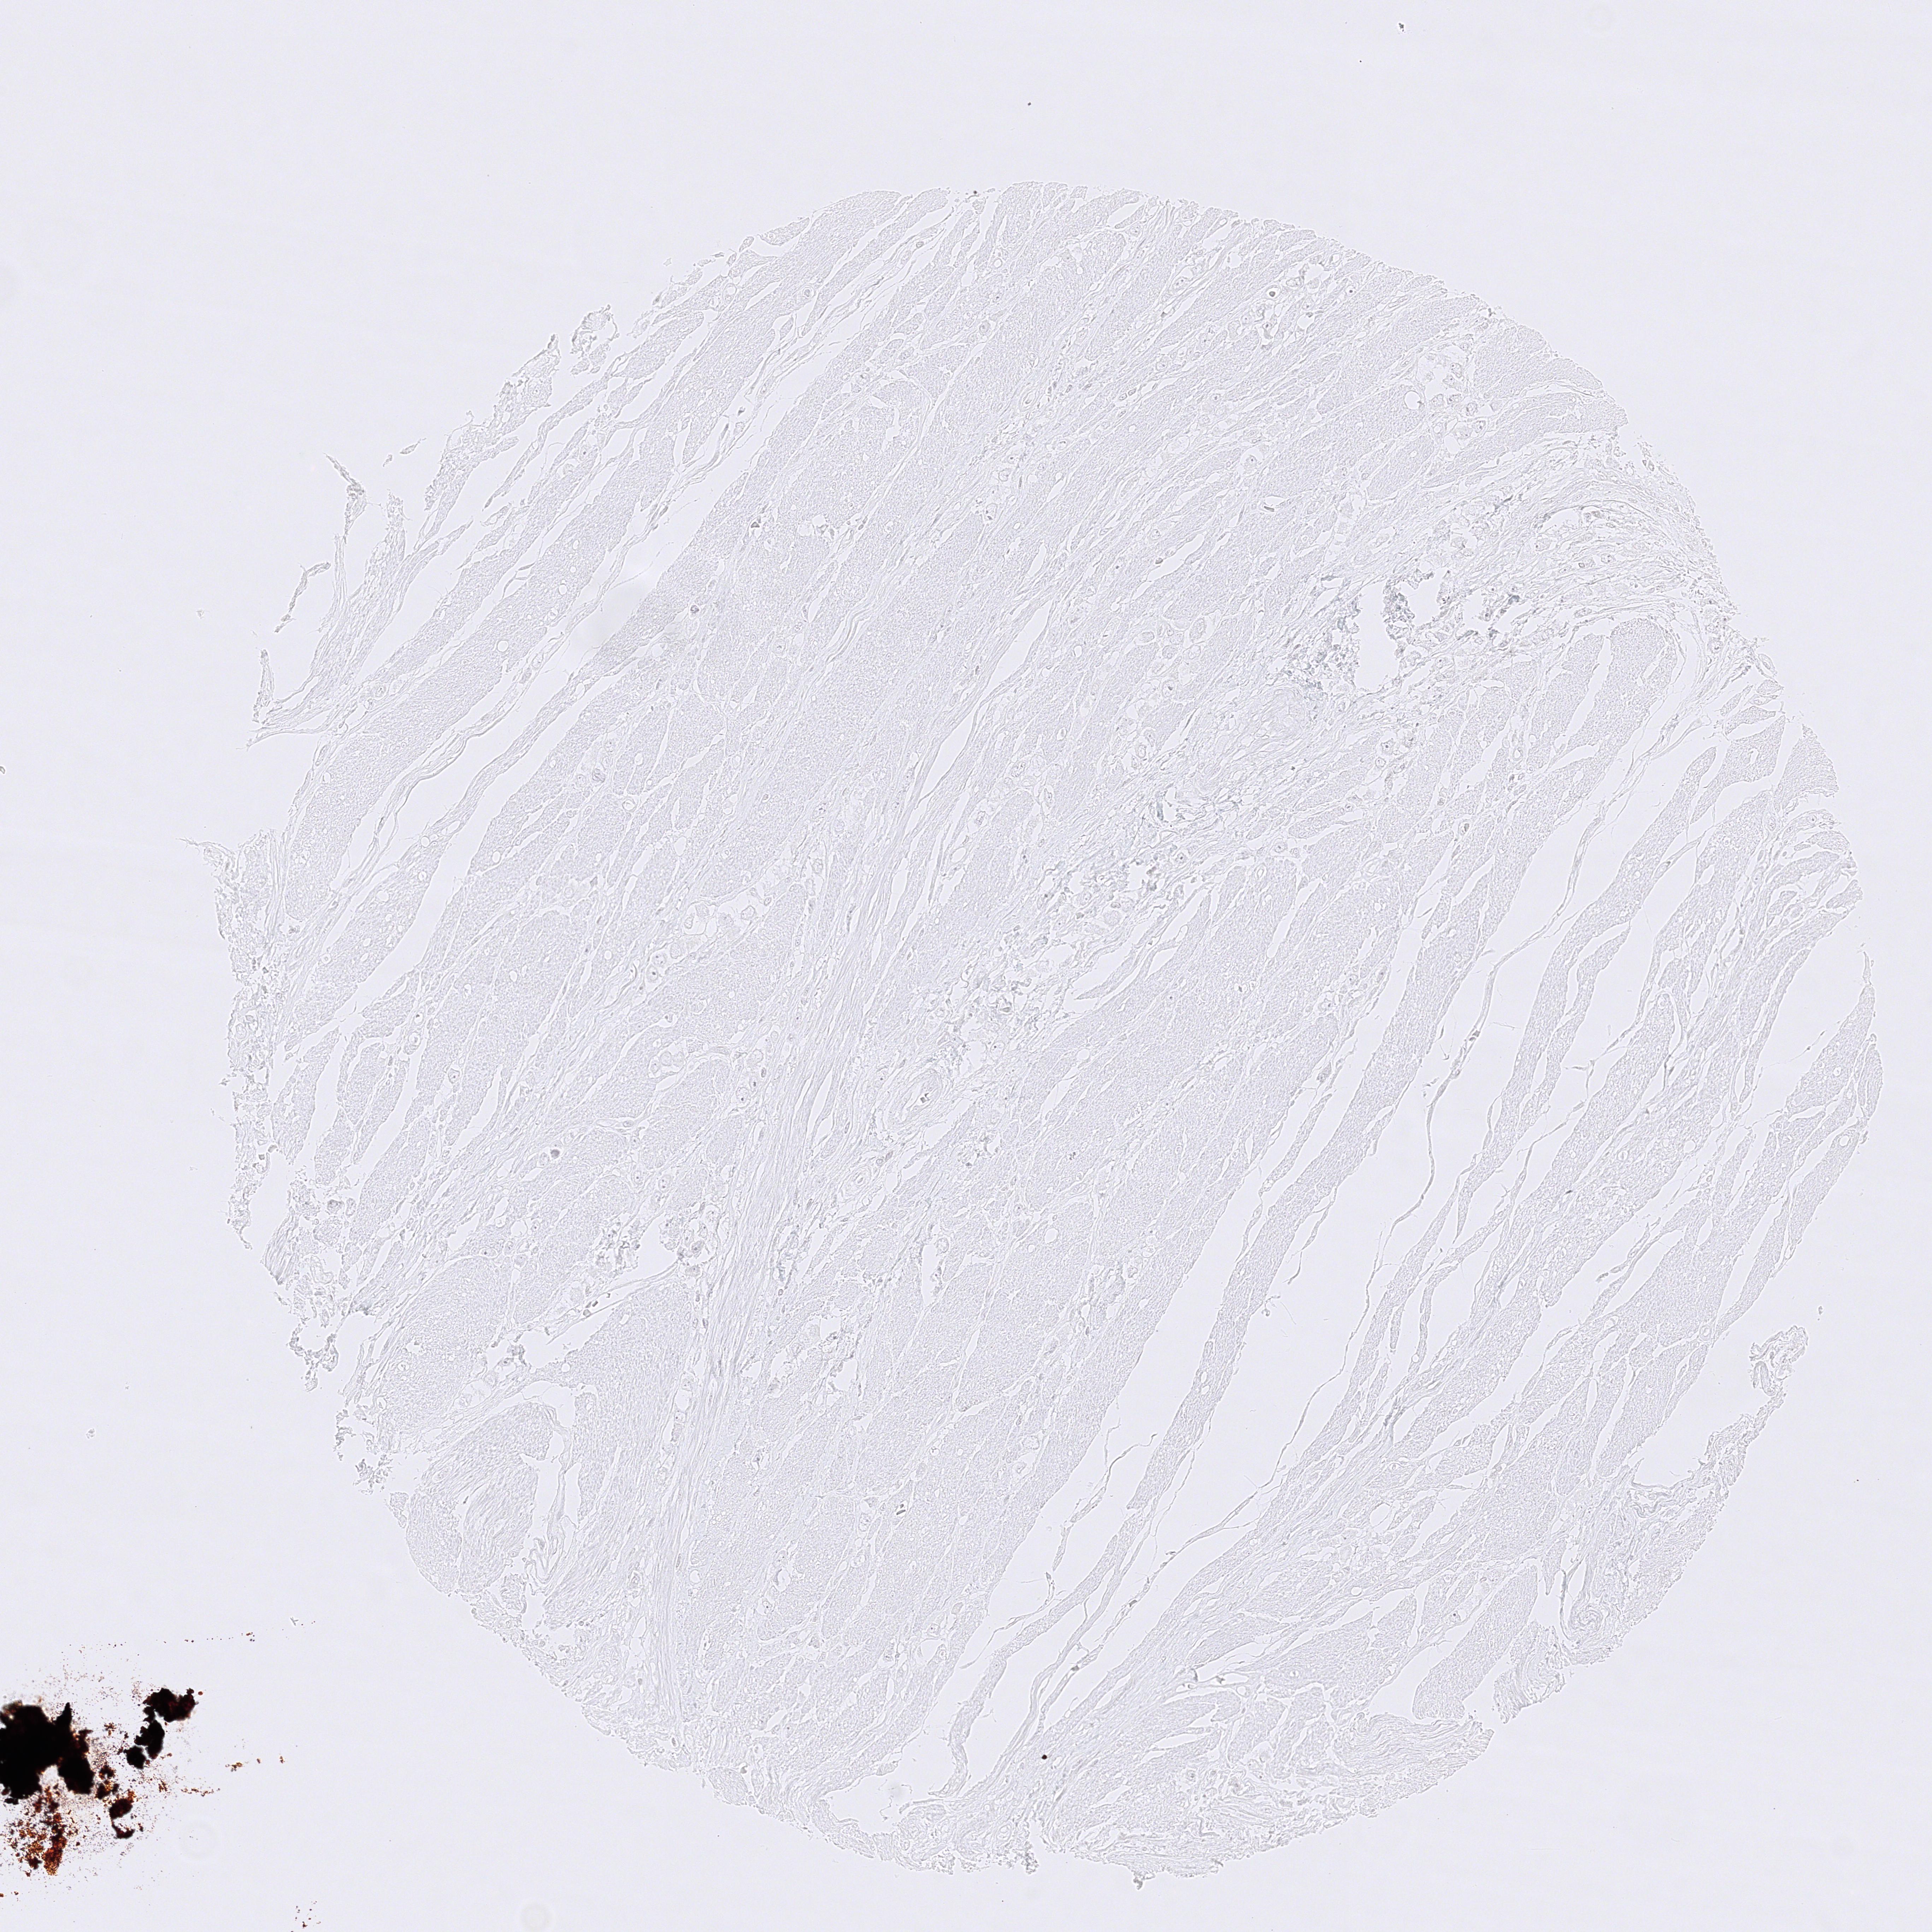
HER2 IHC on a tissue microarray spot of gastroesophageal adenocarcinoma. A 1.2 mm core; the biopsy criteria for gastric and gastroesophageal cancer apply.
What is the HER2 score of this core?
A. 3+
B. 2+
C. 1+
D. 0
D. 0